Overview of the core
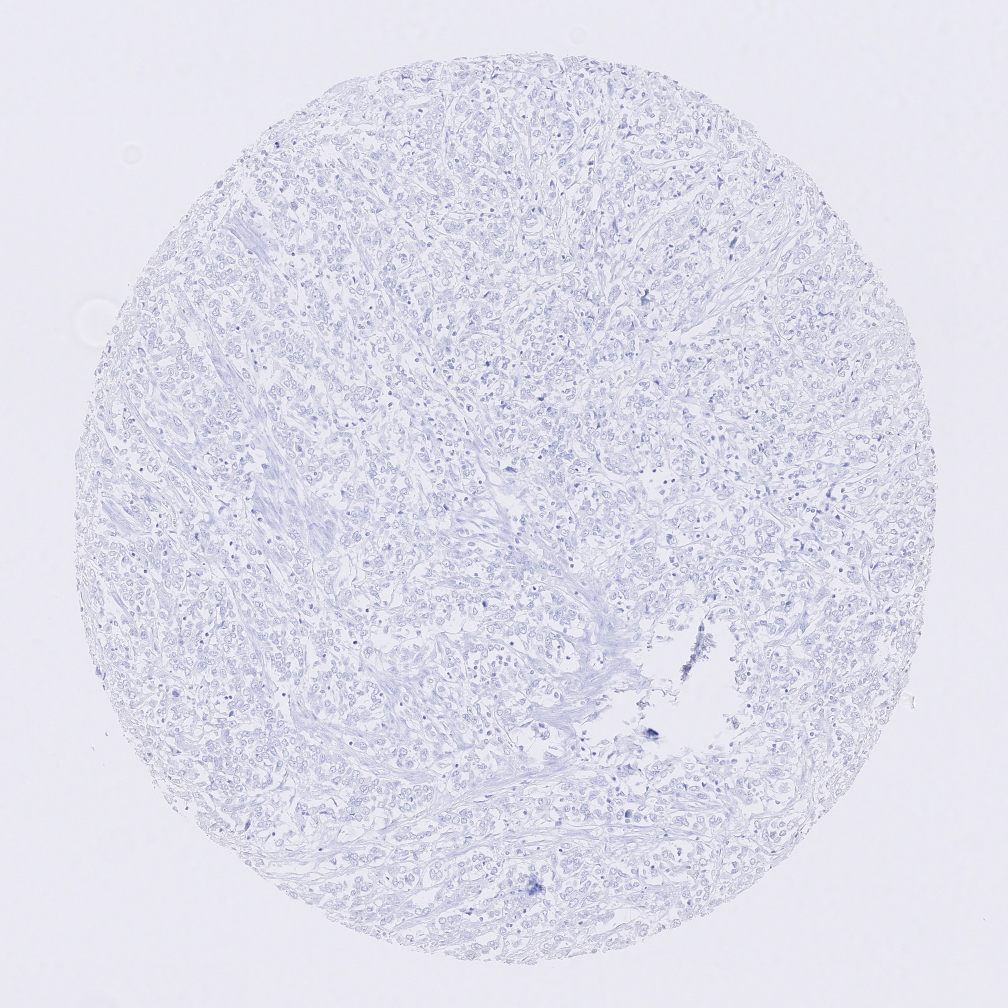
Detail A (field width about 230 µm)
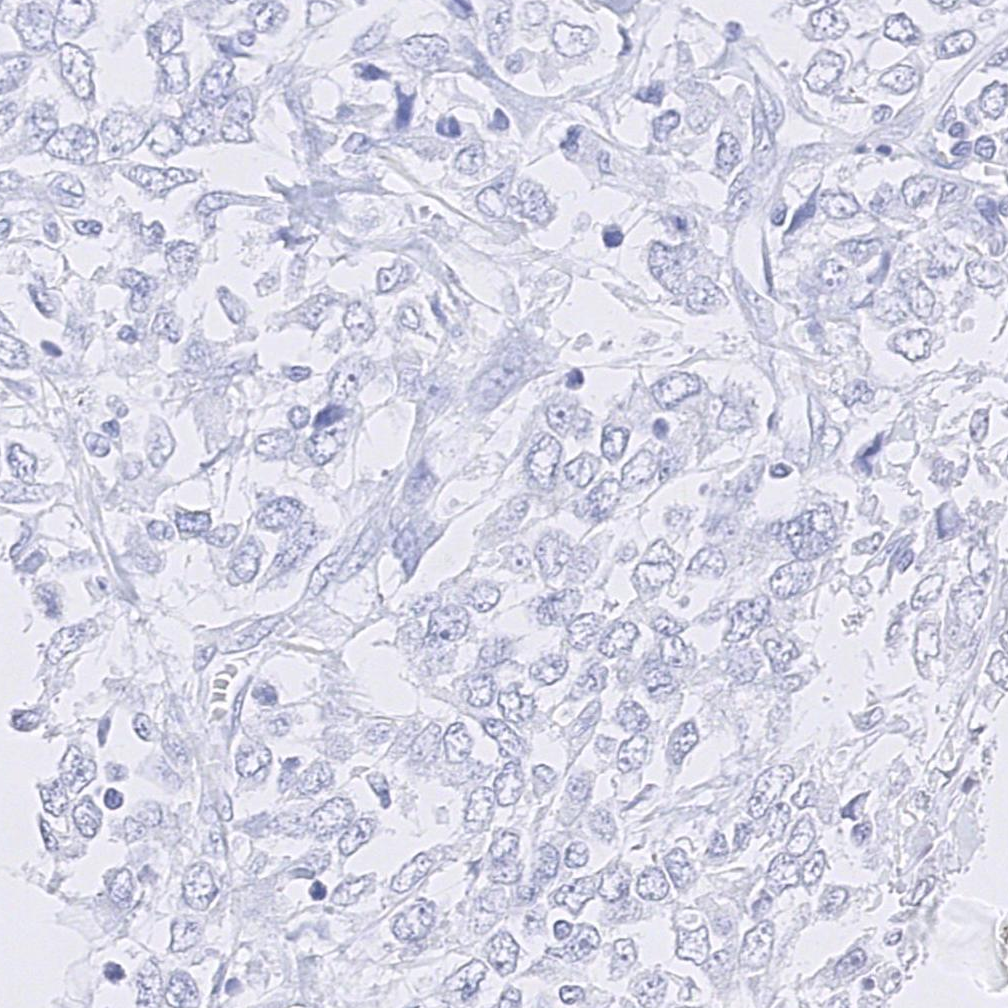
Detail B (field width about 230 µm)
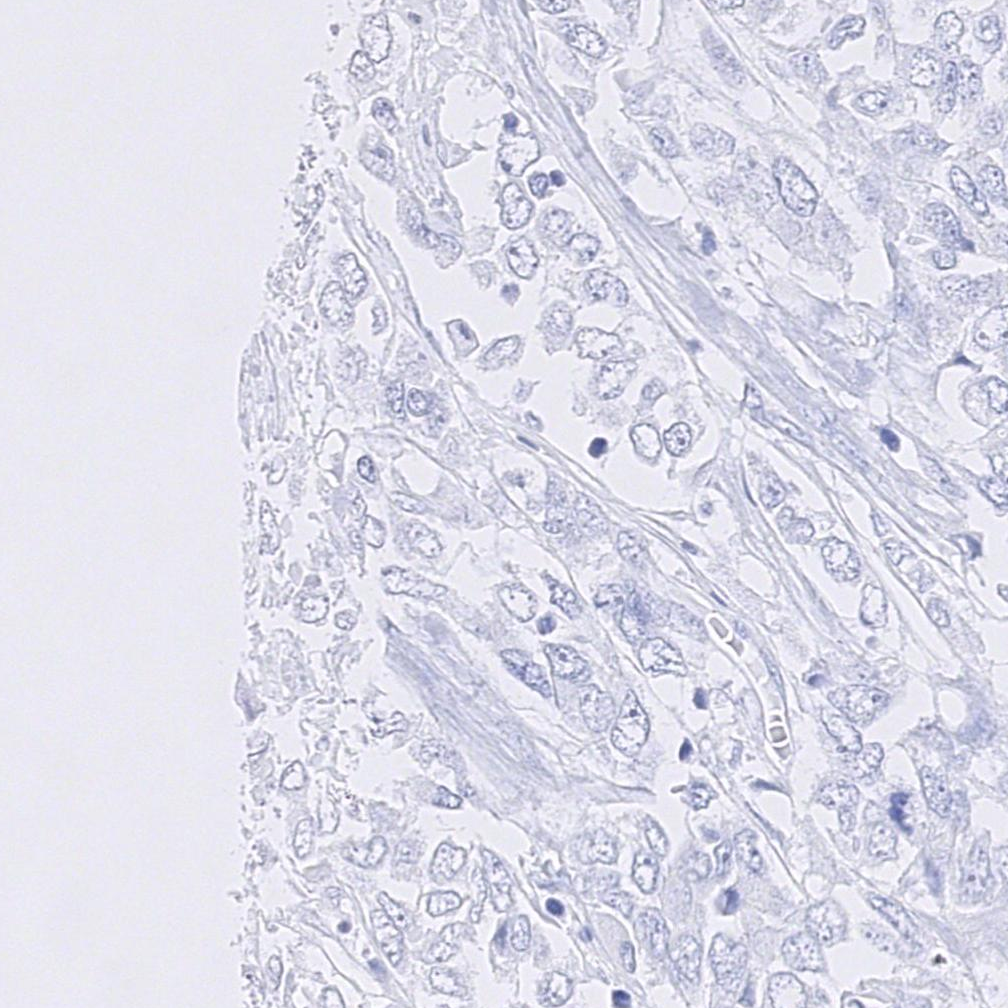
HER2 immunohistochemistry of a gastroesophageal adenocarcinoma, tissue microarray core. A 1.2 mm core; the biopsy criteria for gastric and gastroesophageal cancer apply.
IHC score: 0
Interpretation: negative